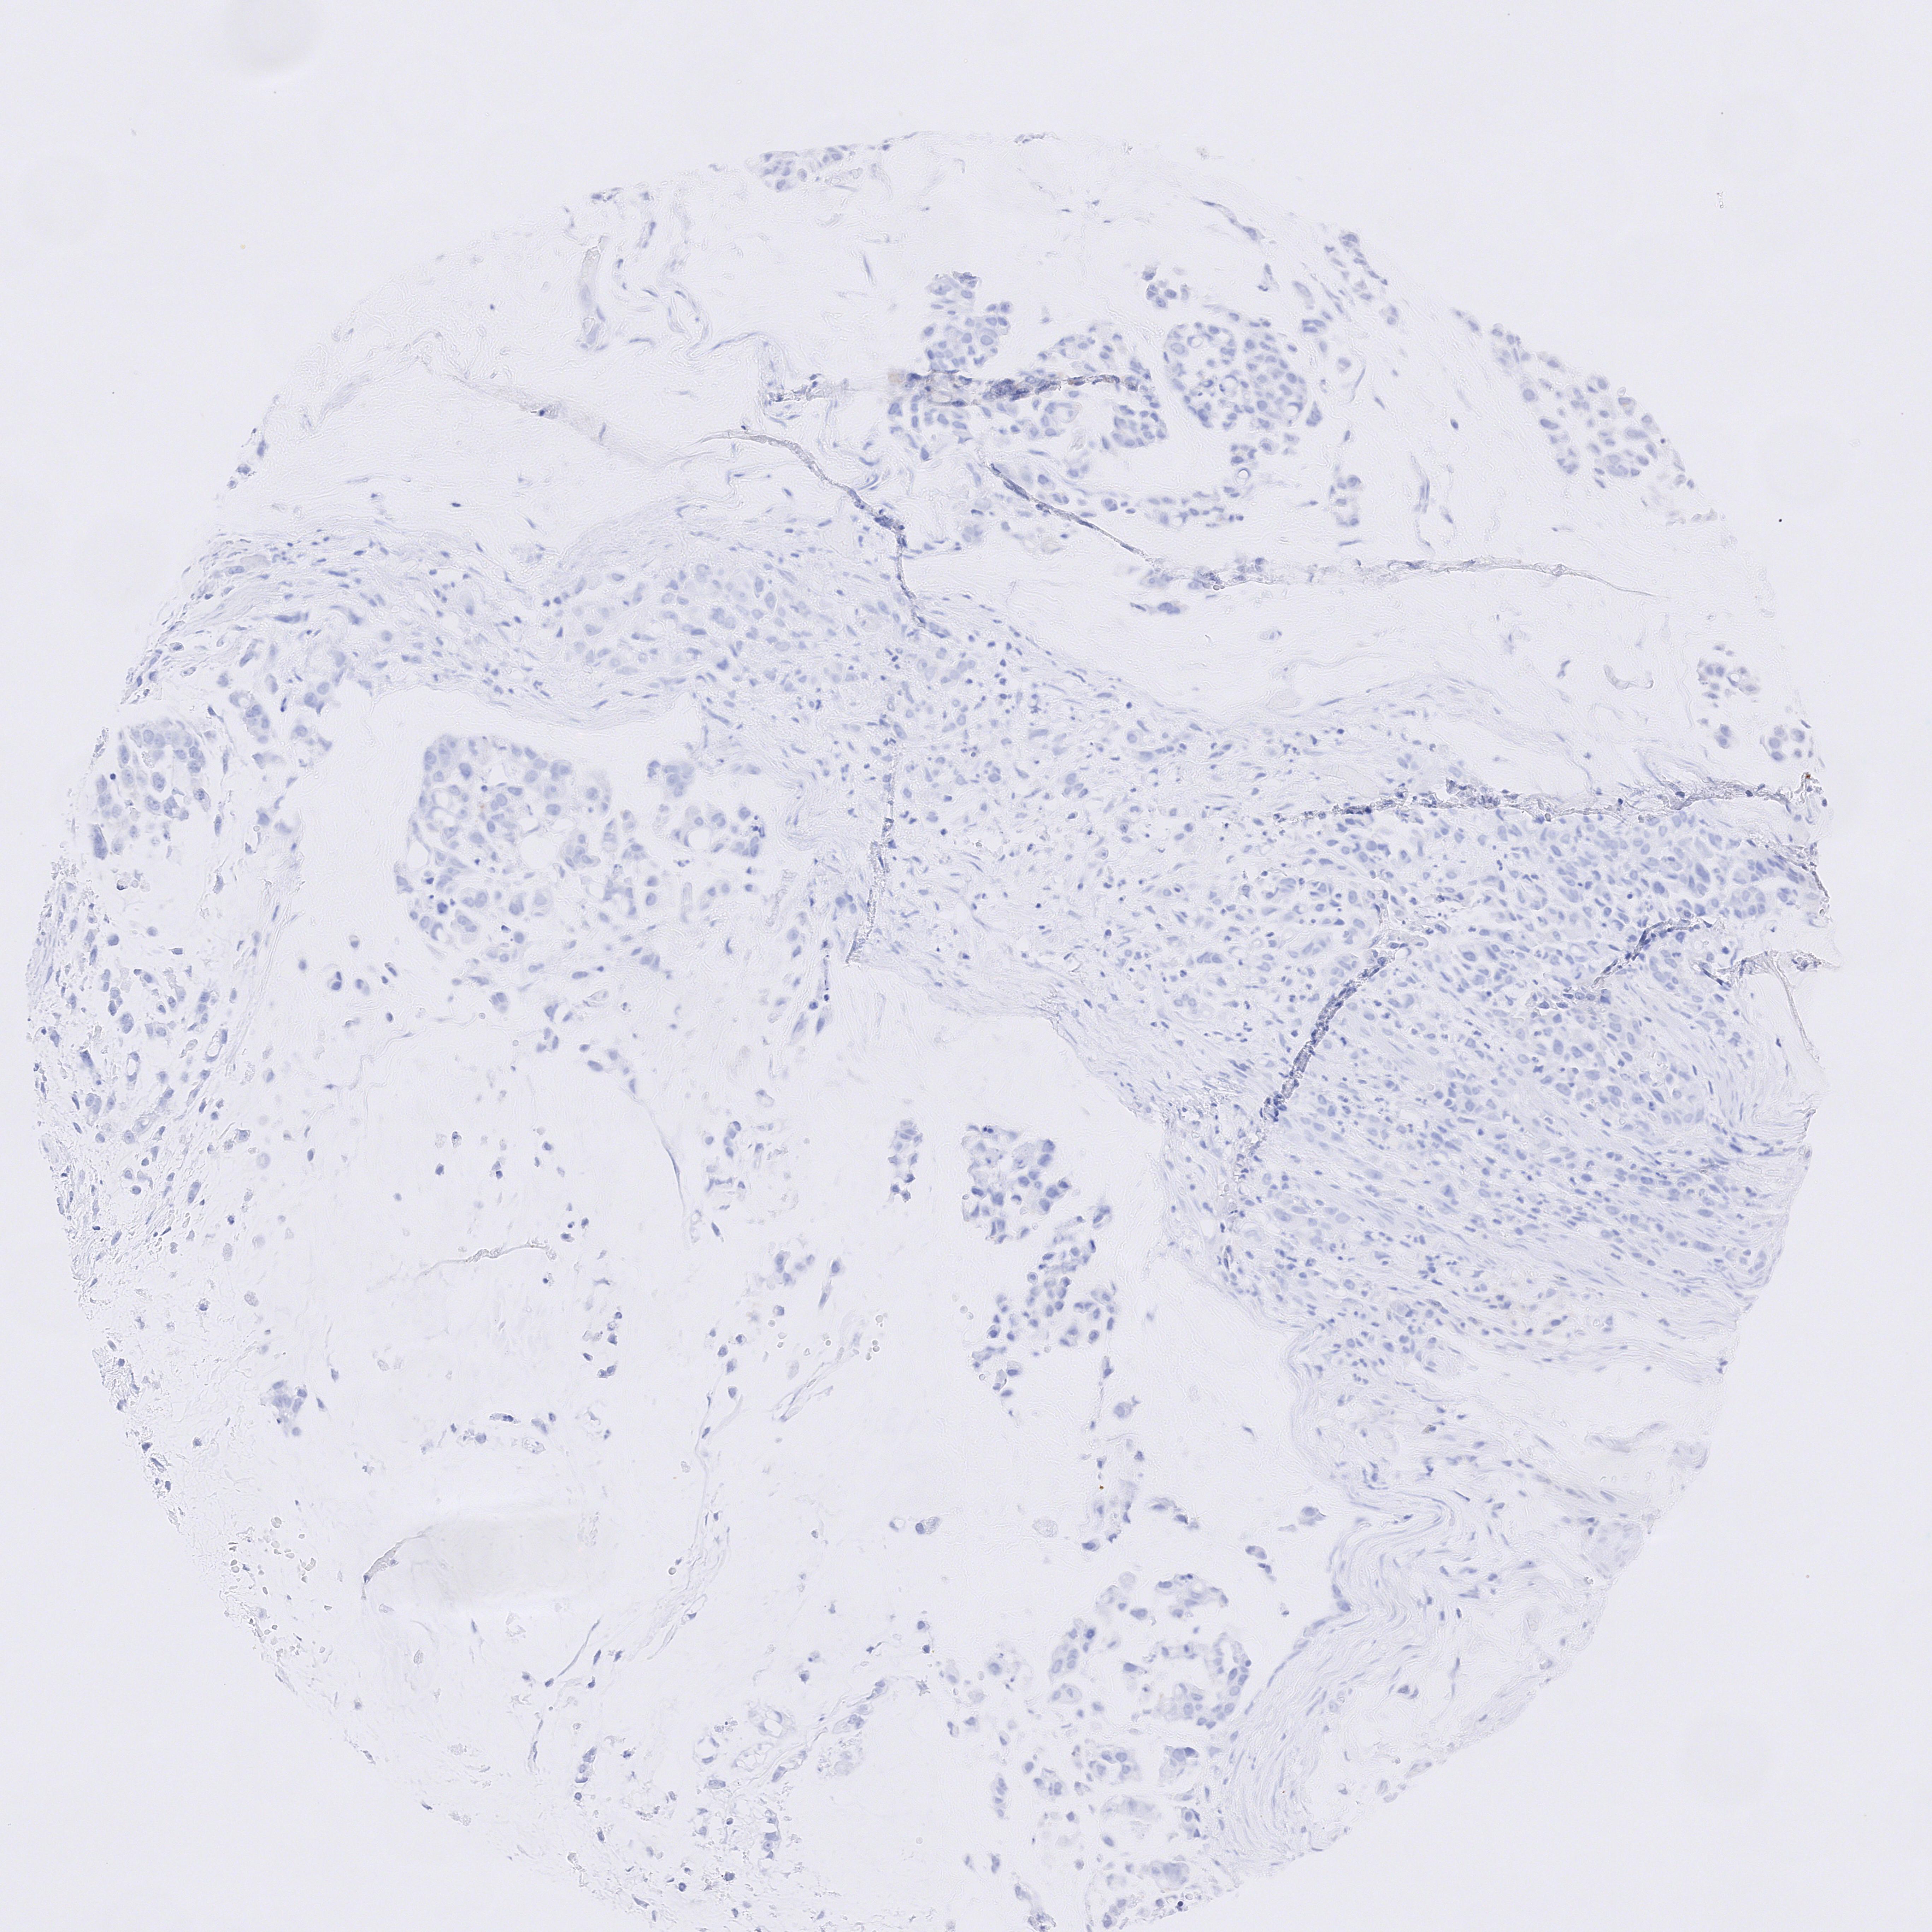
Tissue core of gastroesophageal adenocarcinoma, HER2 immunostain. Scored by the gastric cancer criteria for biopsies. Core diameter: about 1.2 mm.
IHC score: 0
Interpretation: negative